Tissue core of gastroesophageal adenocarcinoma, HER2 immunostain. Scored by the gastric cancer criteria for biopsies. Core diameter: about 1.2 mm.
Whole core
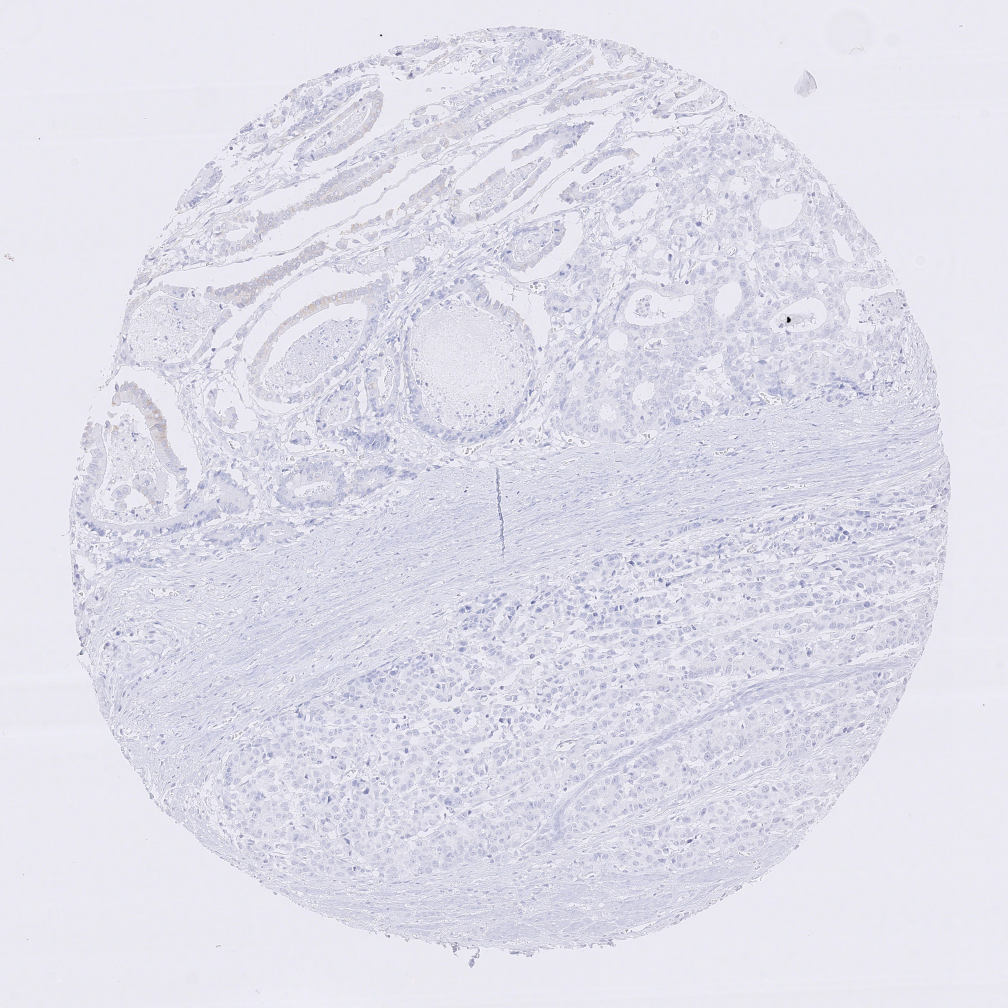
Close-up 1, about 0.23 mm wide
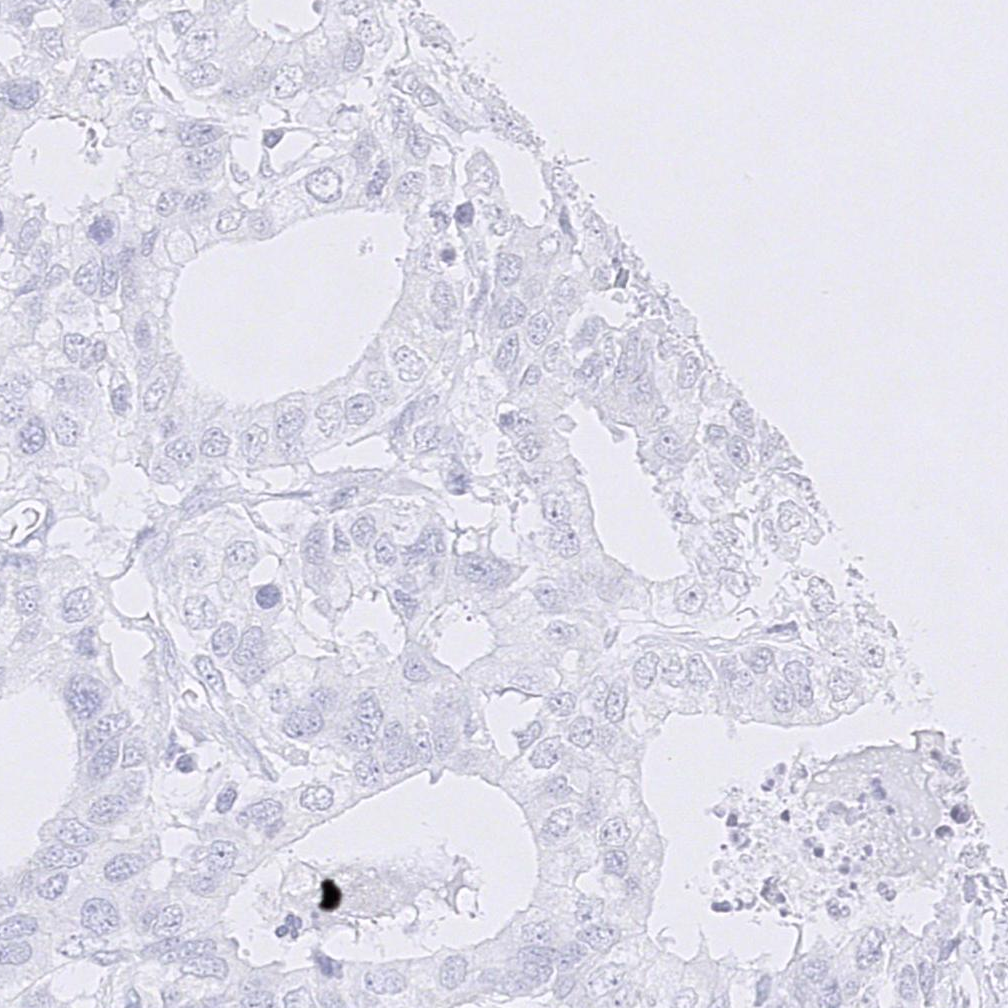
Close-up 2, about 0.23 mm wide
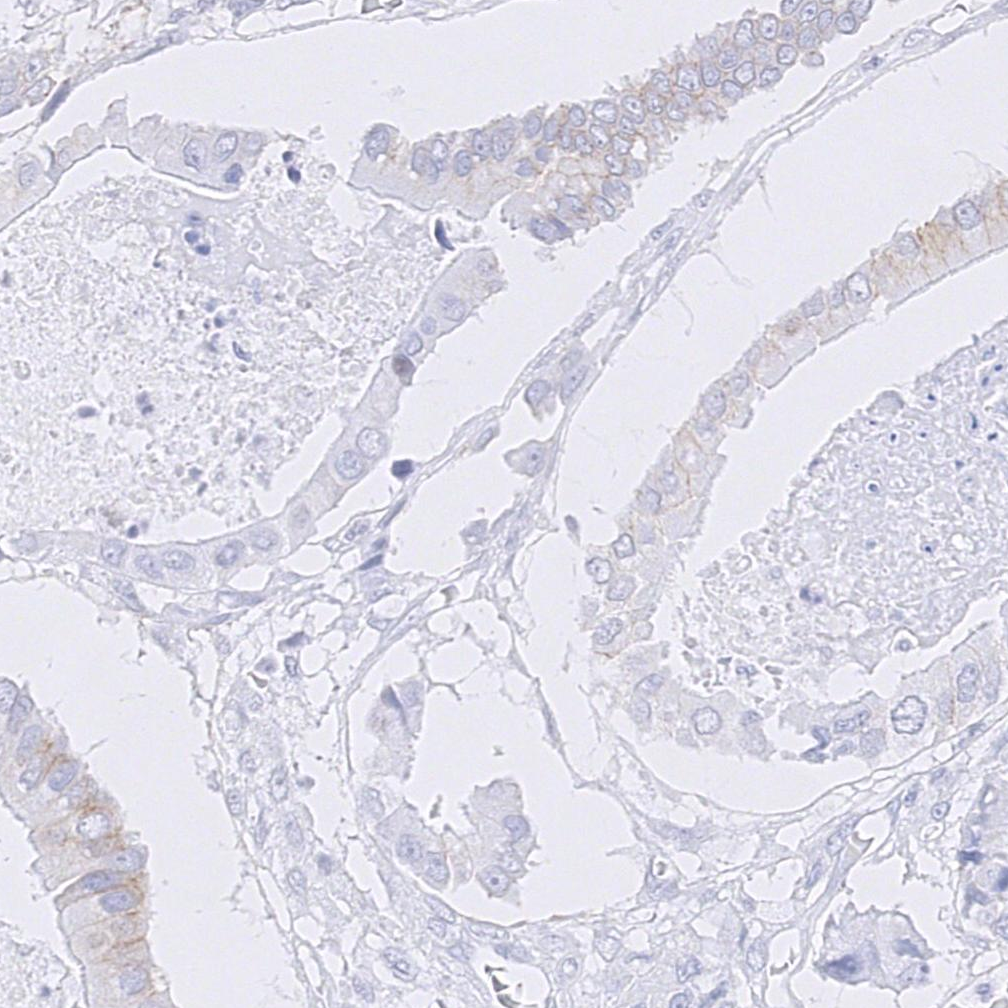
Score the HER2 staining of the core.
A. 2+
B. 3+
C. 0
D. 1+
C. 0